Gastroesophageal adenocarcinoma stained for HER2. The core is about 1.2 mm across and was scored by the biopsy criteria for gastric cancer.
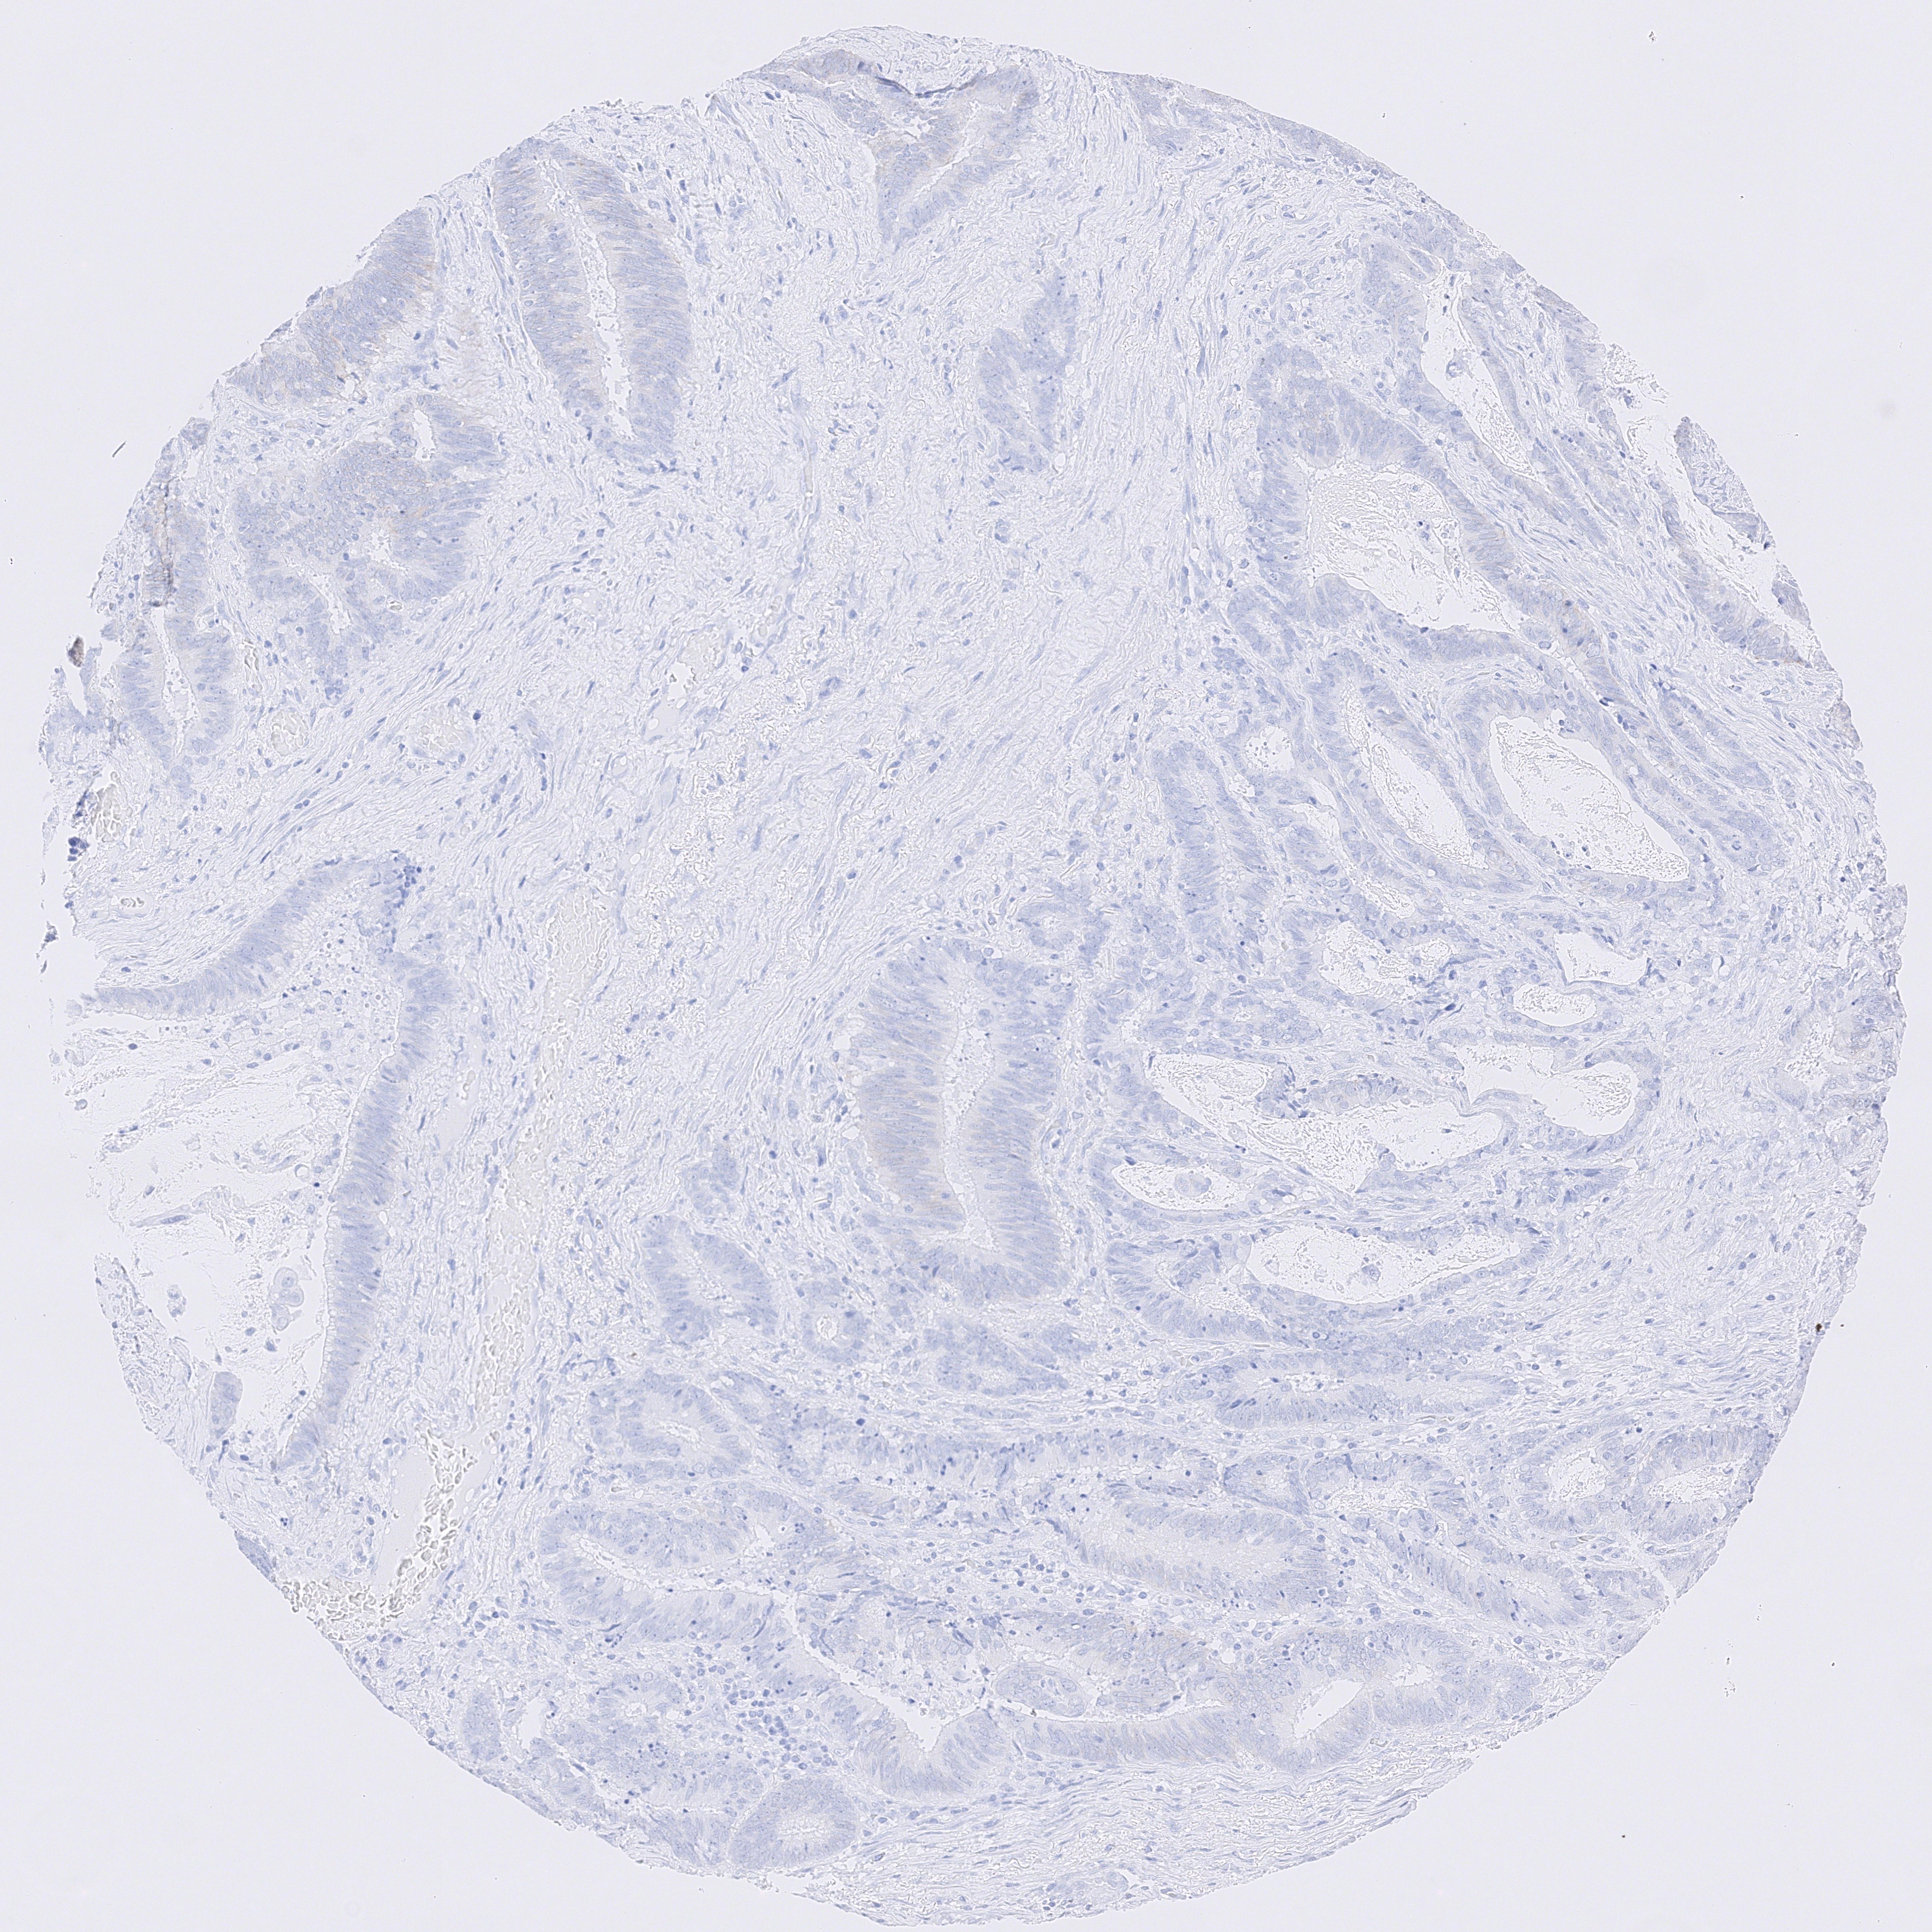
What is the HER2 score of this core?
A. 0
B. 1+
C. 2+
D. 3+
A. 0